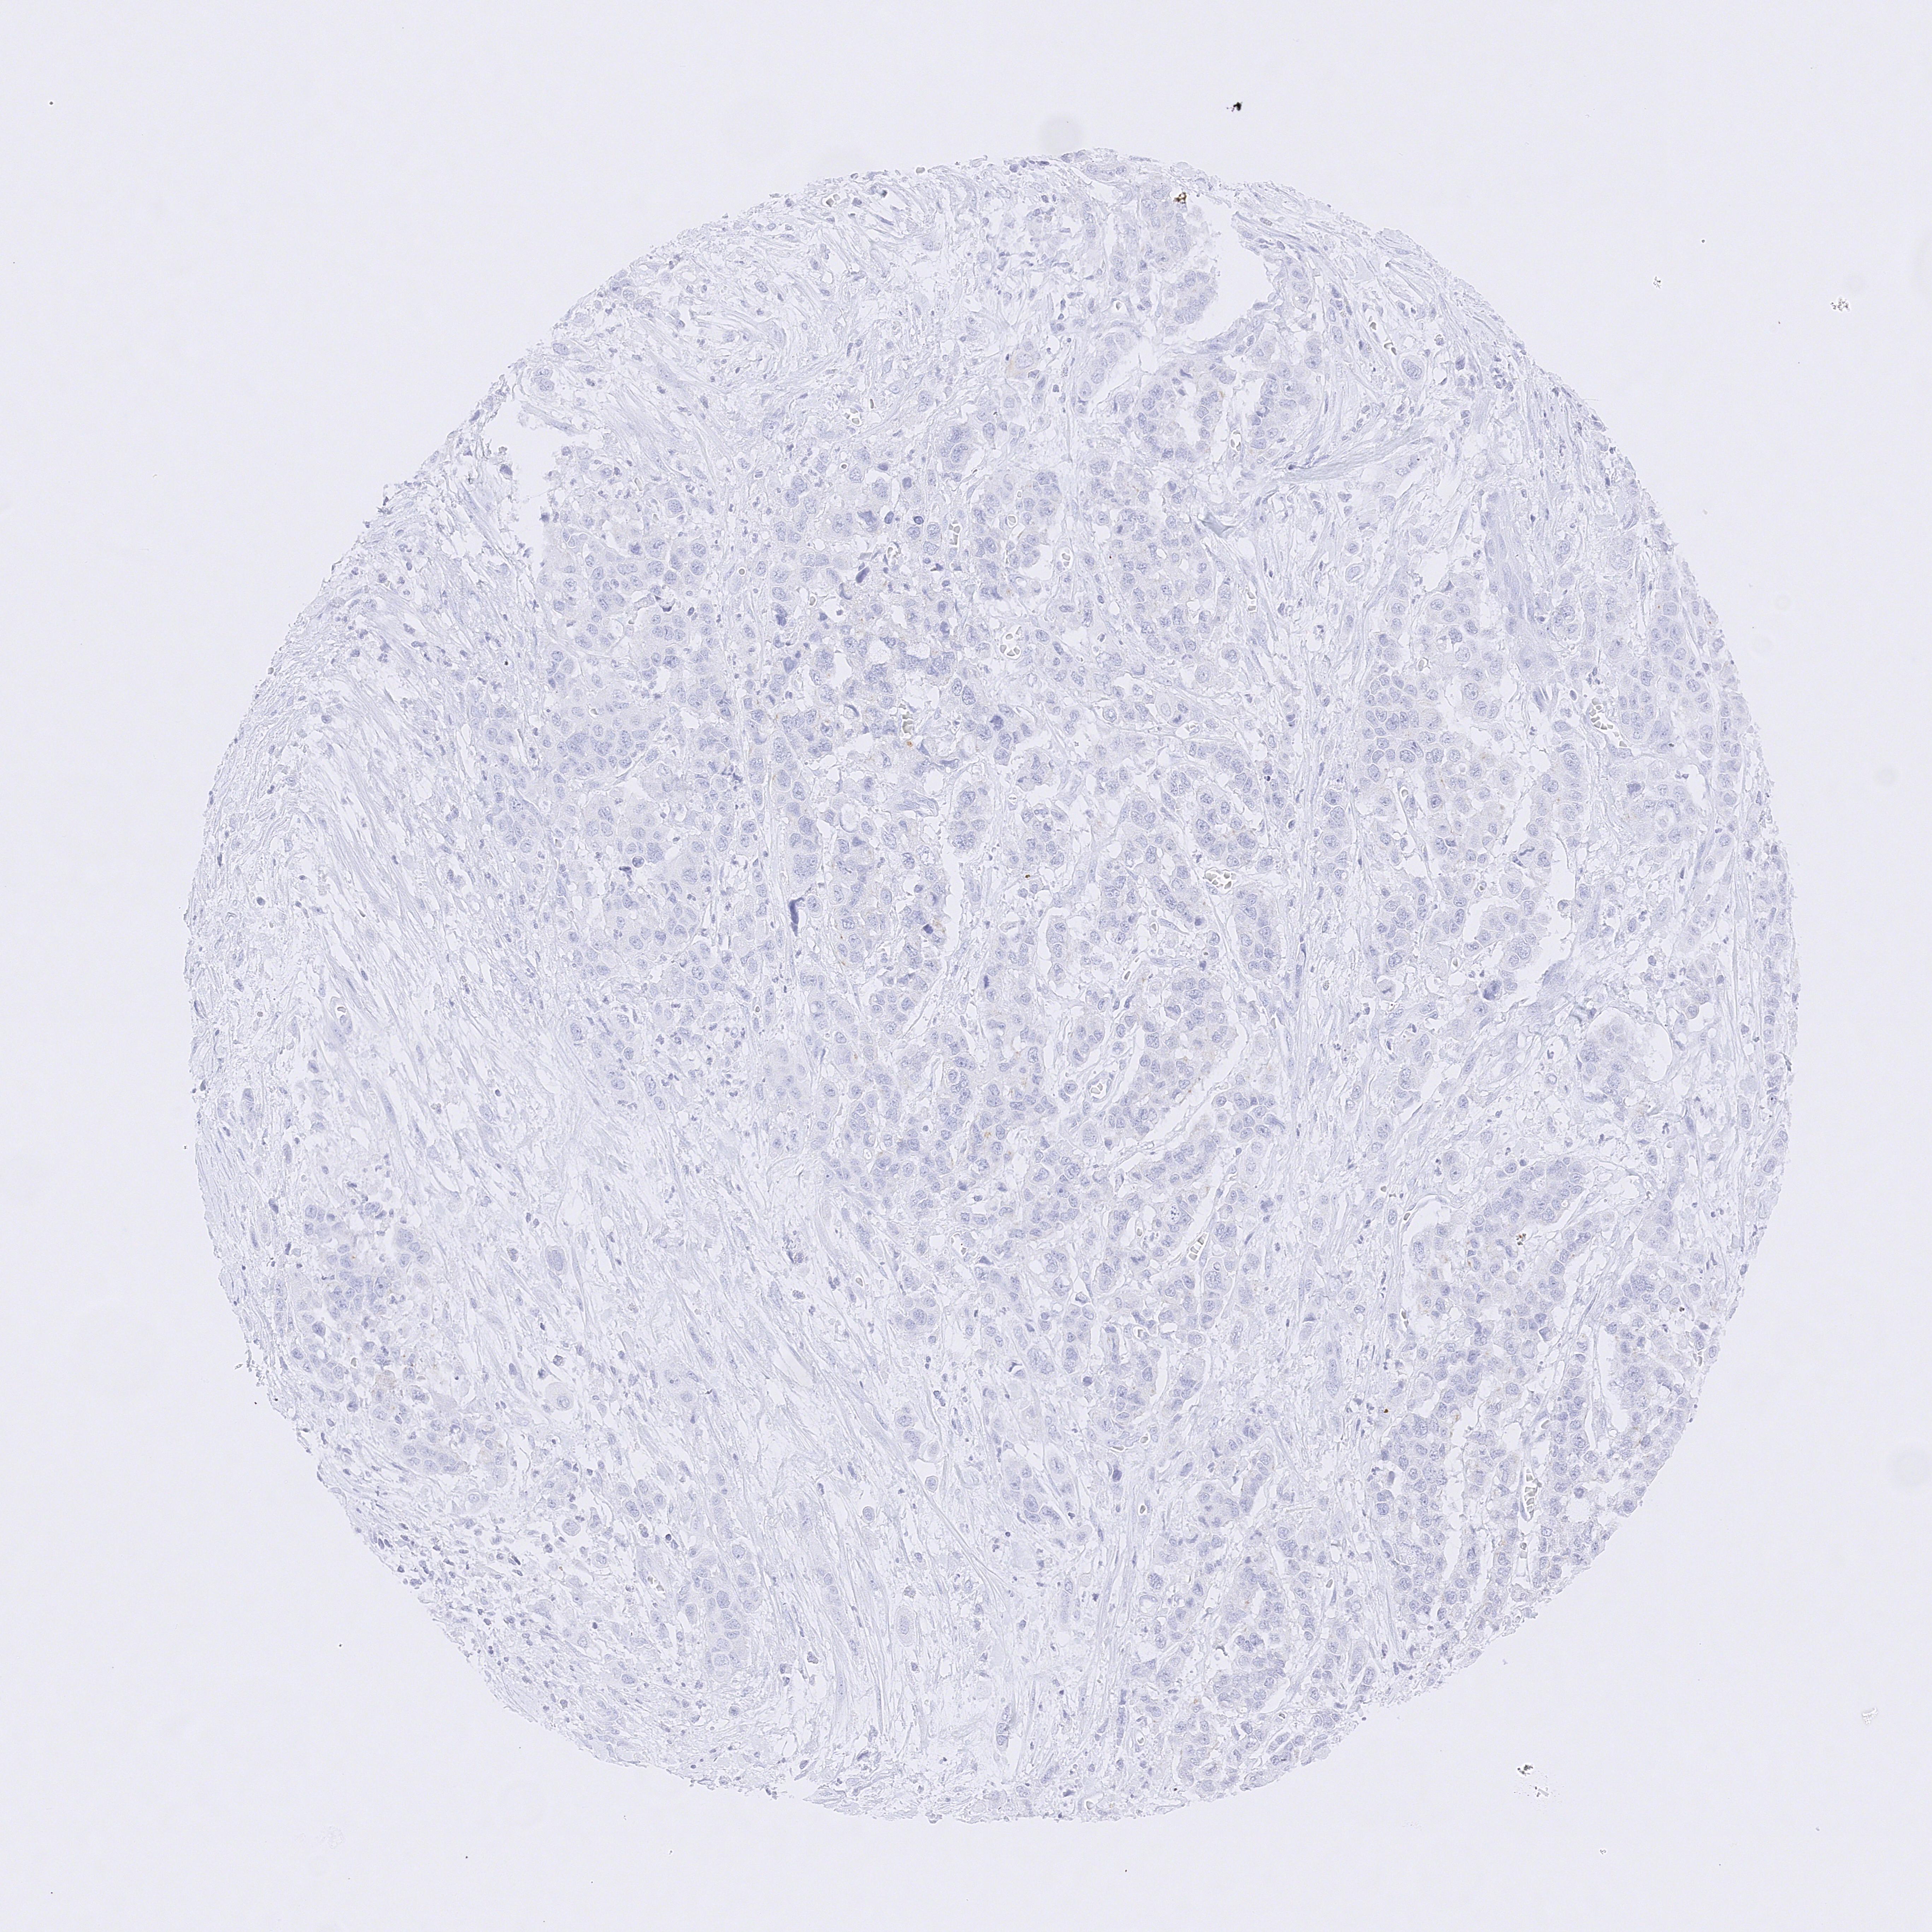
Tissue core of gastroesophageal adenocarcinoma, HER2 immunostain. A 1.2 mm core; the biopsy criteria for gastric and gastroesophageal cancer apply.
{"her2_ihc_score": "0", "interpretation": "negative"}